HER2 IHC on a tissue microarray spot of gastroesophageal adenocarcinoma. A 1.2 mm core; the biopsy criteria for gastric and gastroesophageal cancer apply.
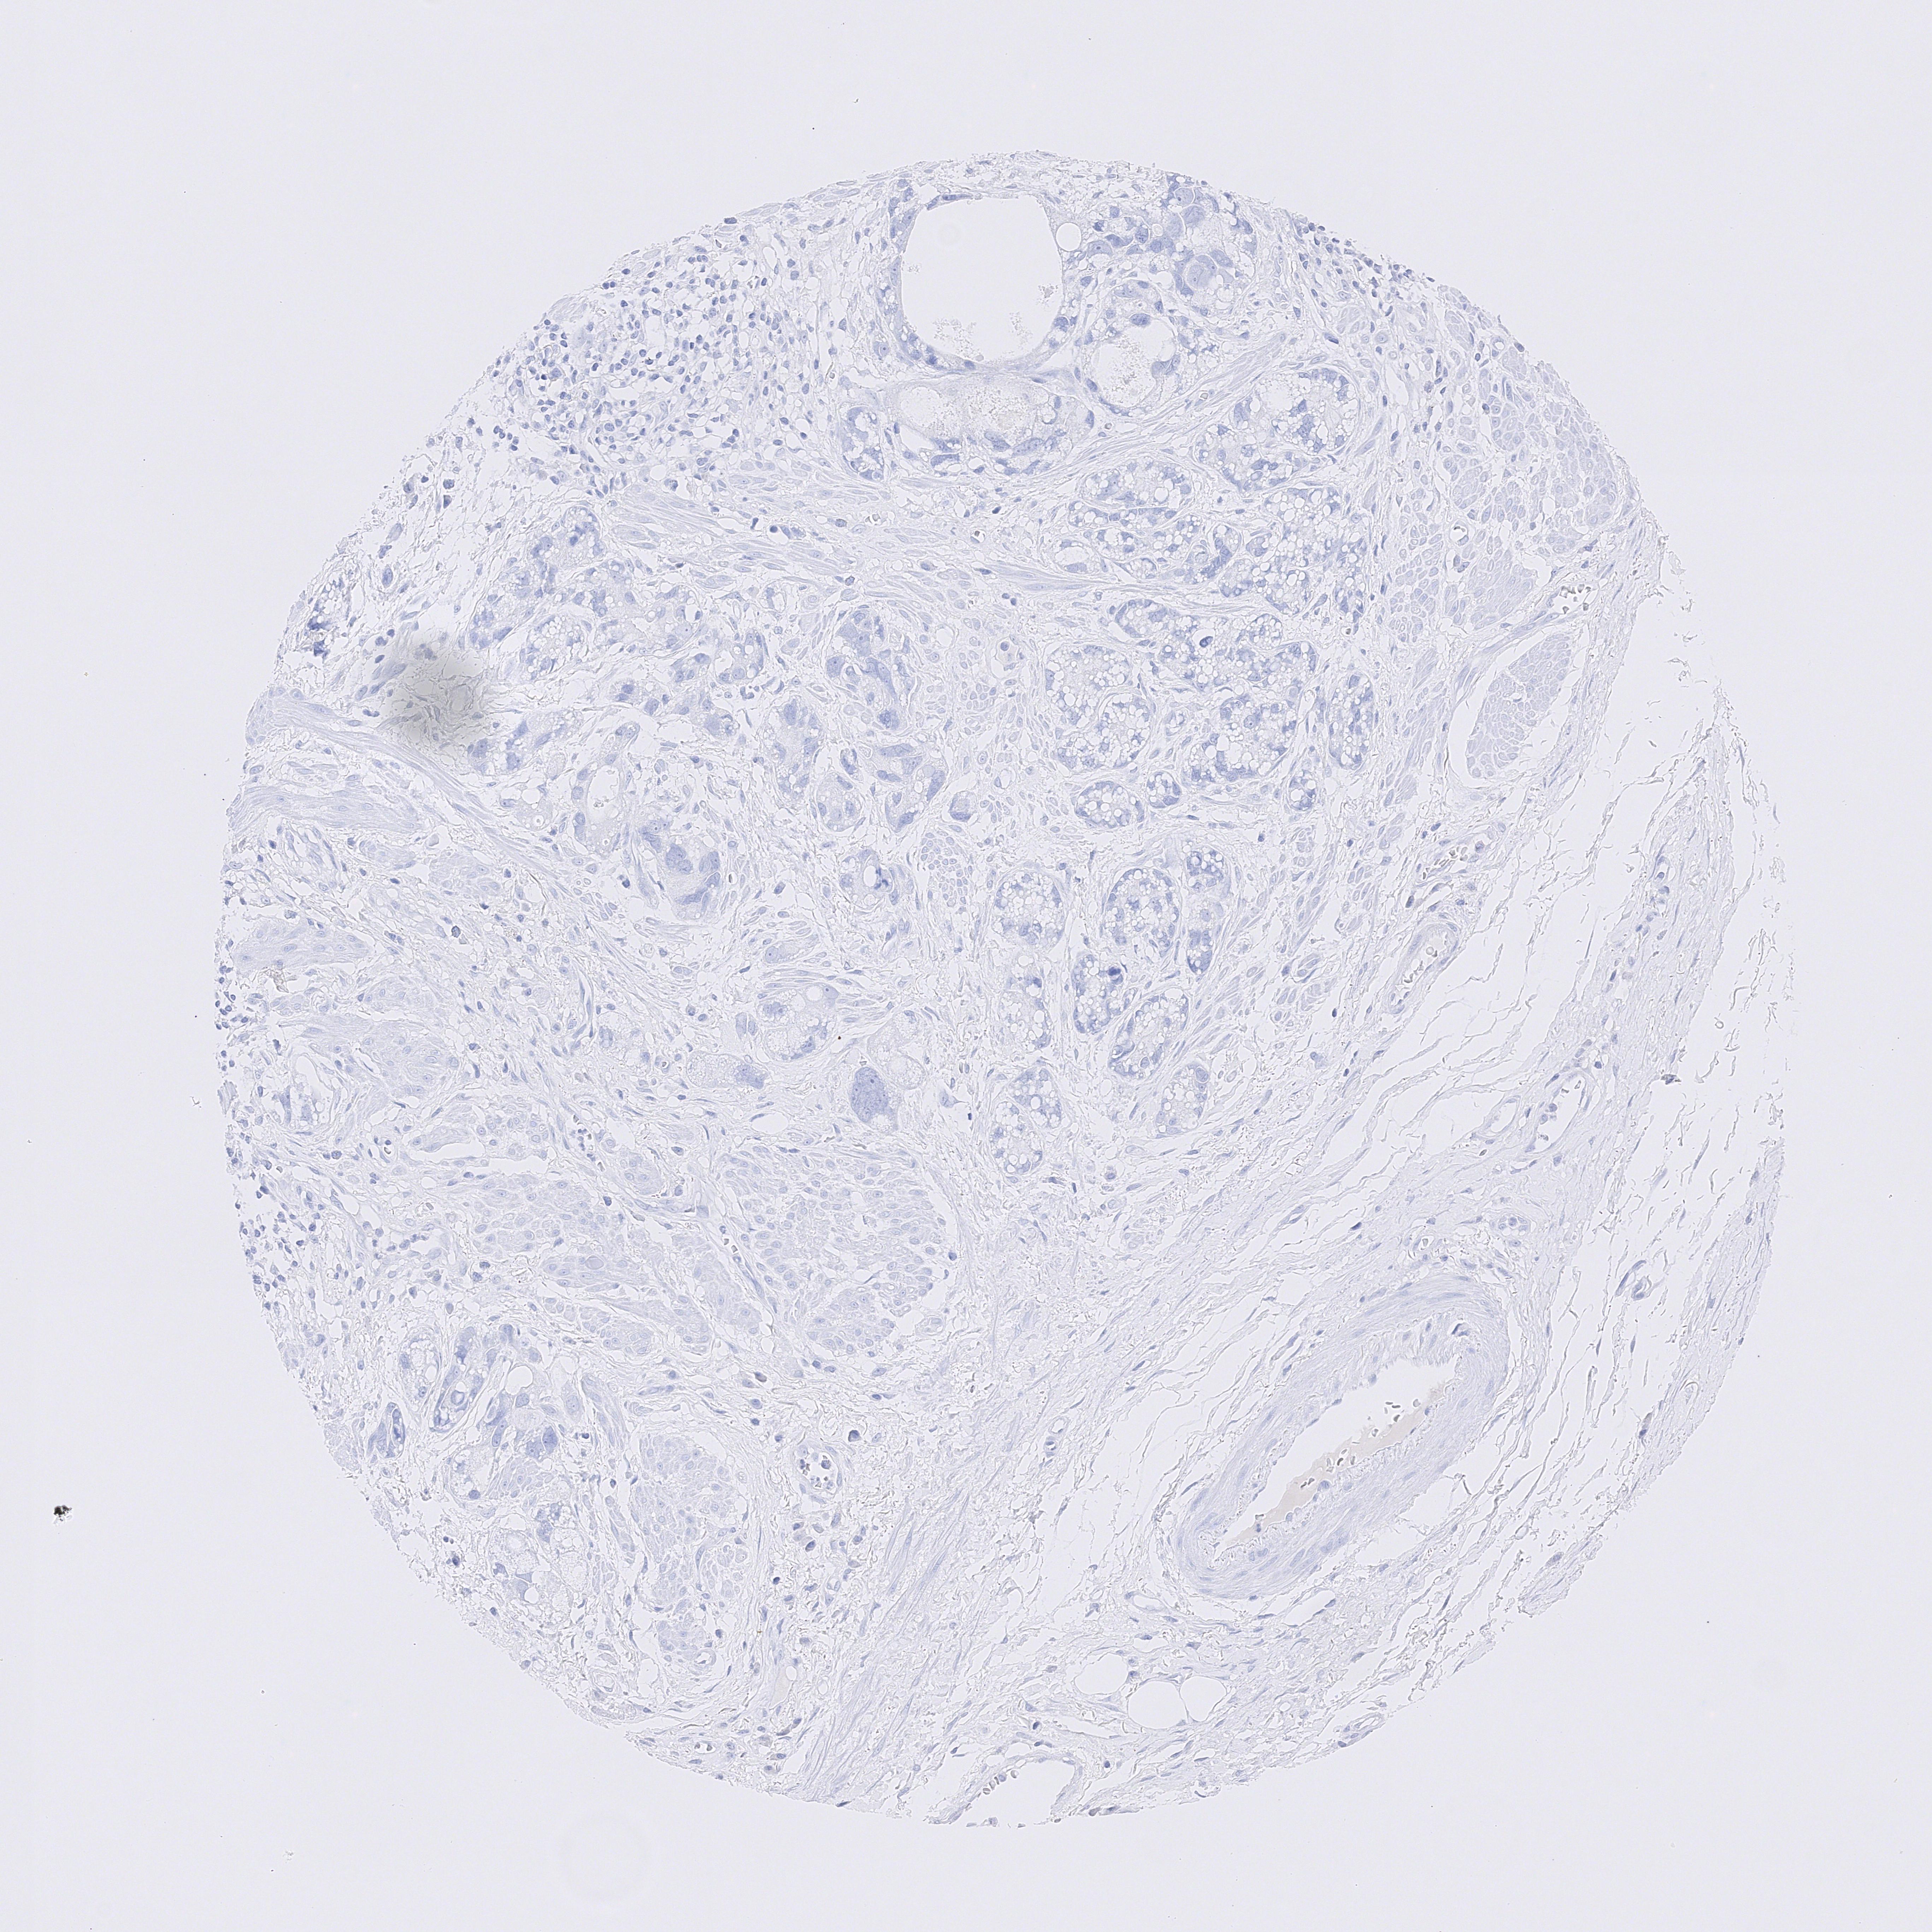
HER2 score 0, negative.